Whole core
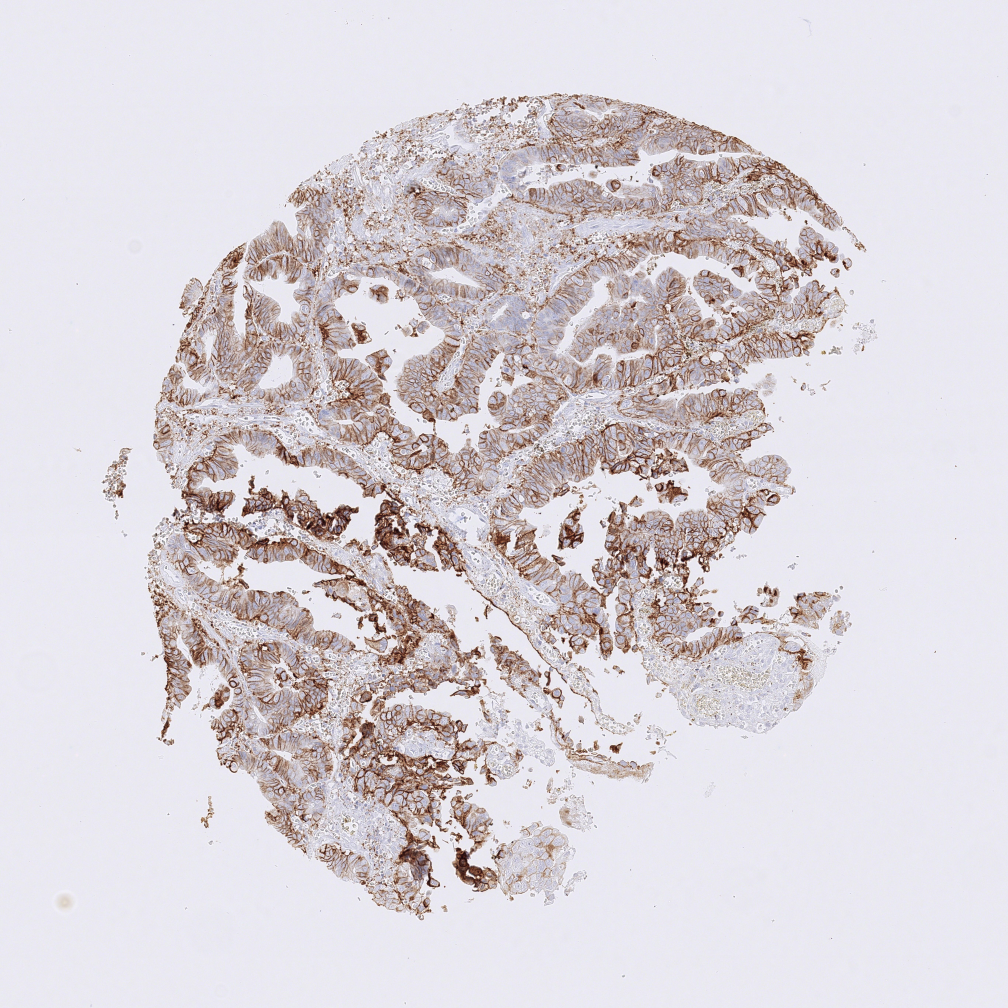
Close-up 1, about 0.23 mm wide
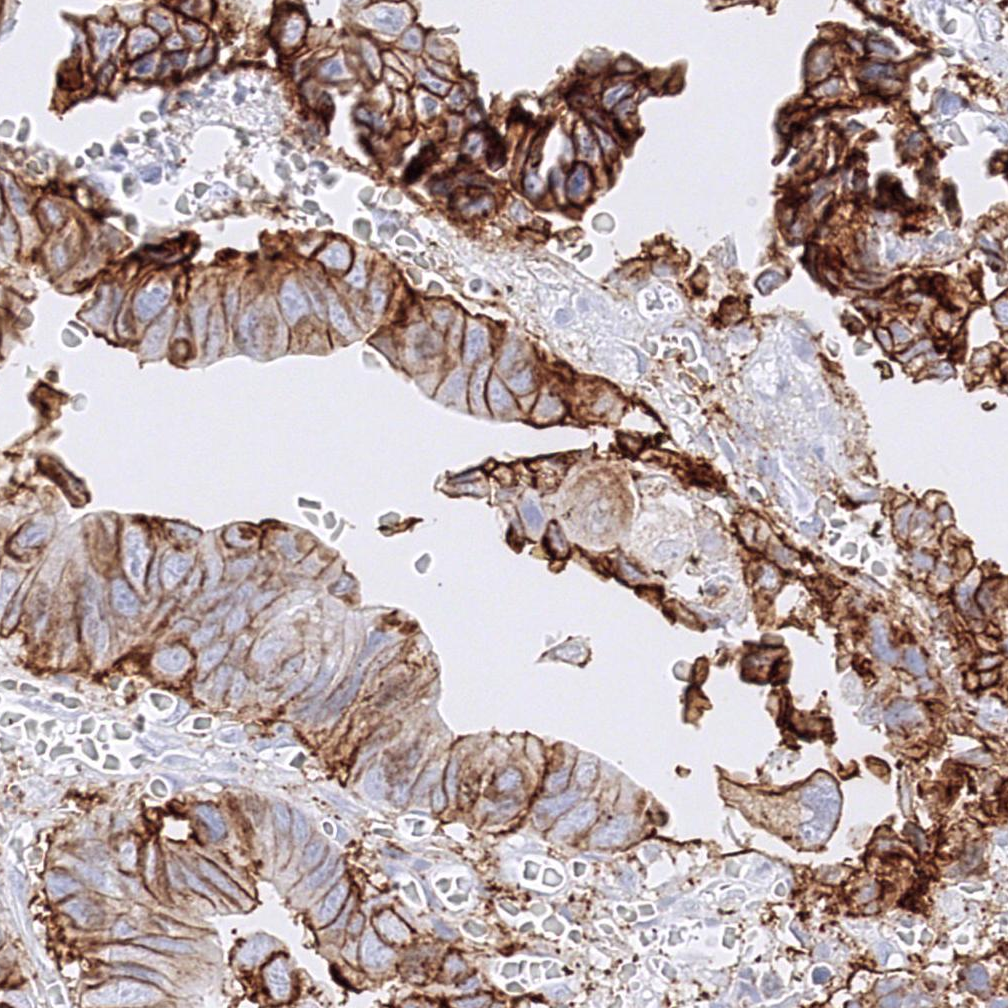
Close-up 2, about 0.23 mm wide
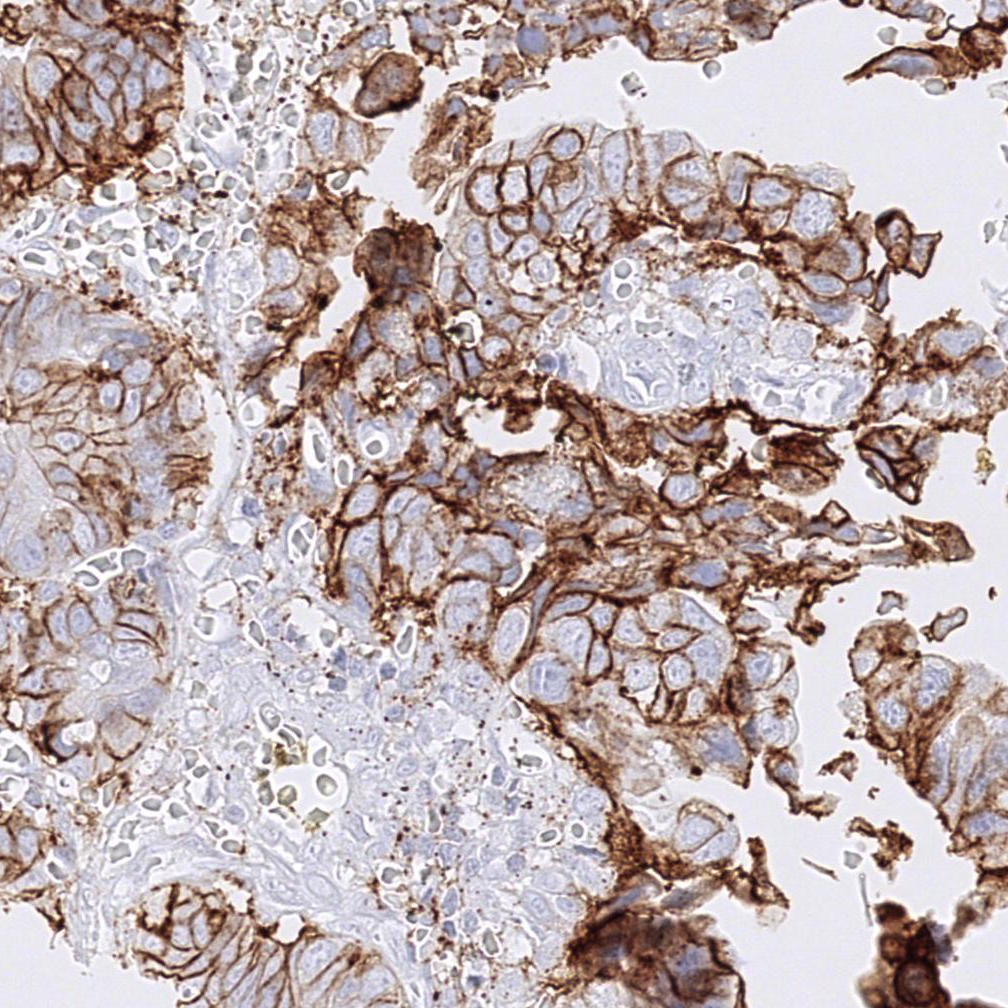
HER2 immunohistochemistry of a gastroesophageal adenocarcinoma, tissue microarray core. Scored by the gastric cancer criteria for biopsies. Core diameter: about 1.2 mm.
HER2 IHC score: 3+
Interpretation: positive